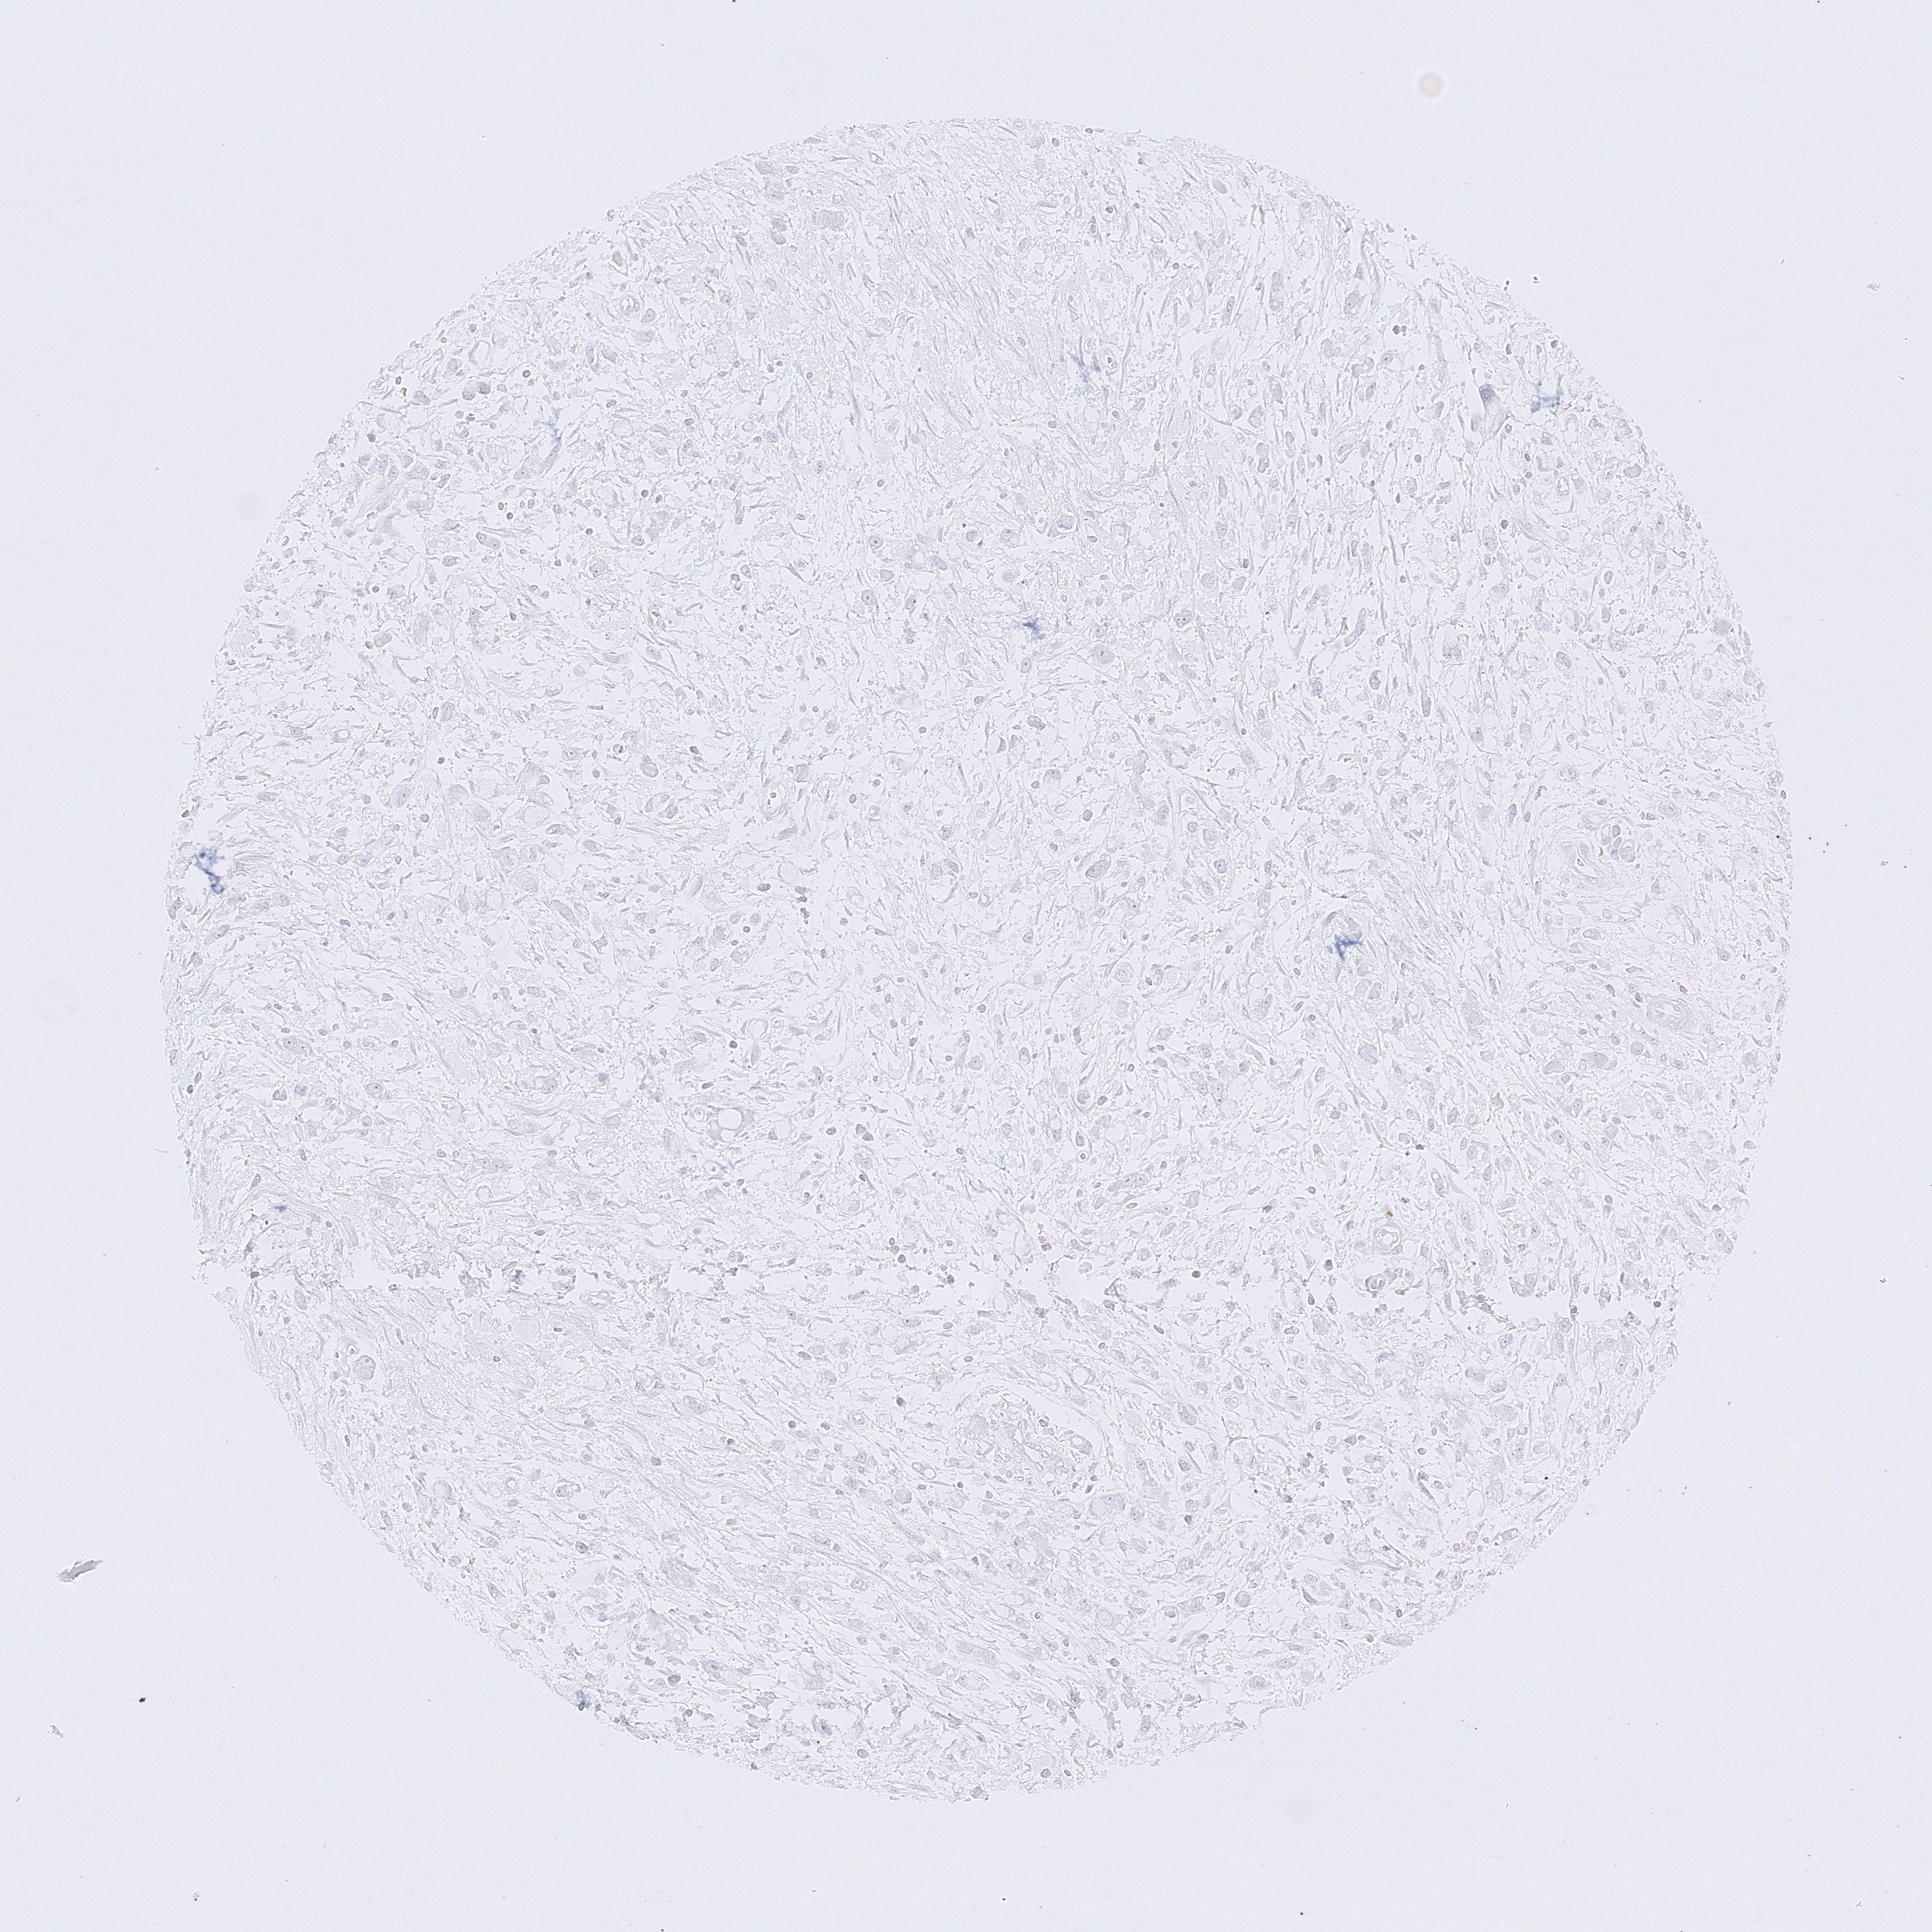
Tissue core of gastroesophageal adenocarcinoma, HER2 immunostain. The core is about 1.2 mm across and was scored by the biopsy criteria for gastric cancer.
HER2 score: 0
Interpretation: negative